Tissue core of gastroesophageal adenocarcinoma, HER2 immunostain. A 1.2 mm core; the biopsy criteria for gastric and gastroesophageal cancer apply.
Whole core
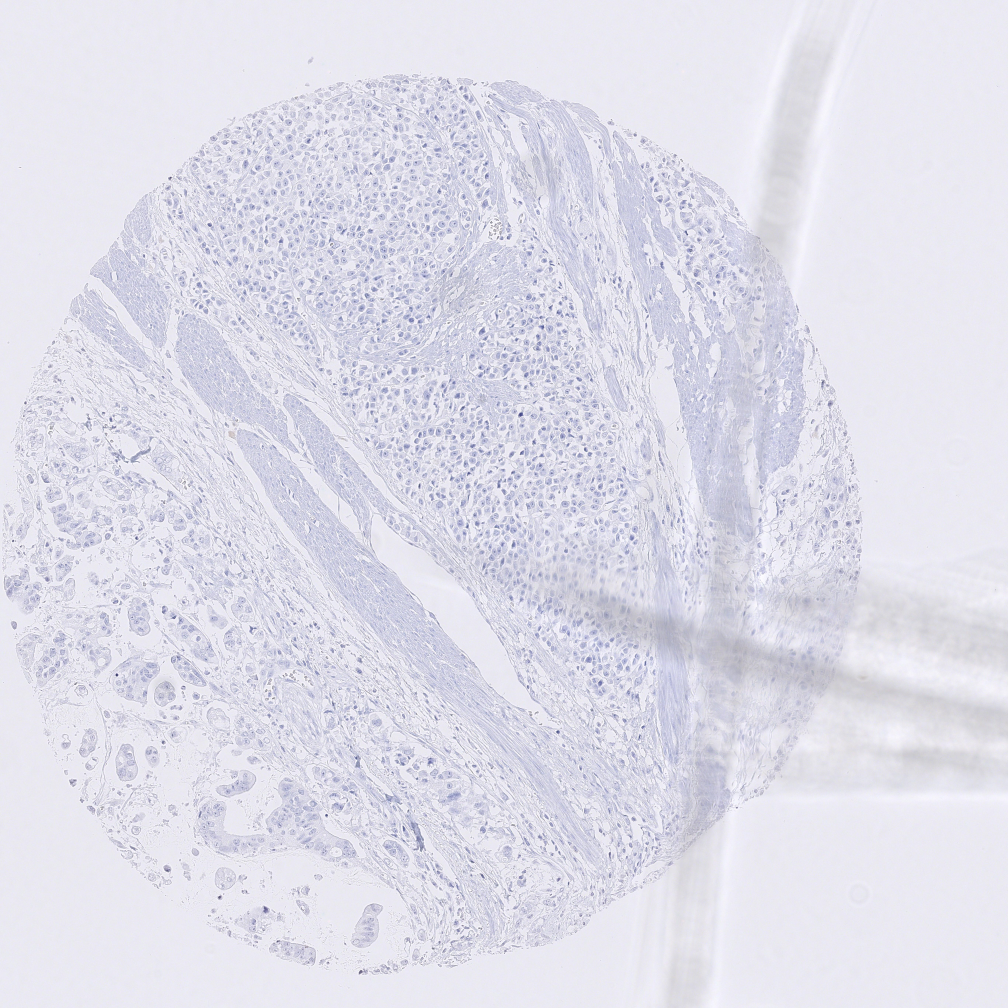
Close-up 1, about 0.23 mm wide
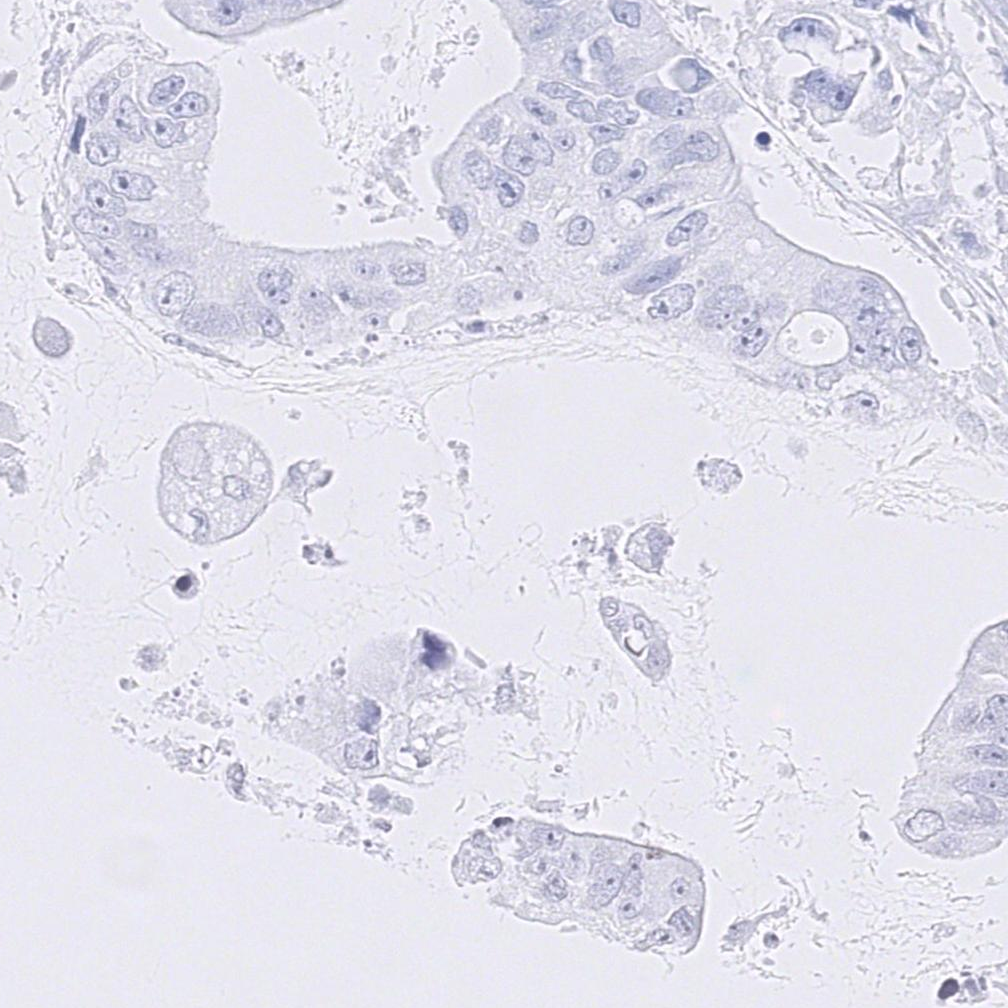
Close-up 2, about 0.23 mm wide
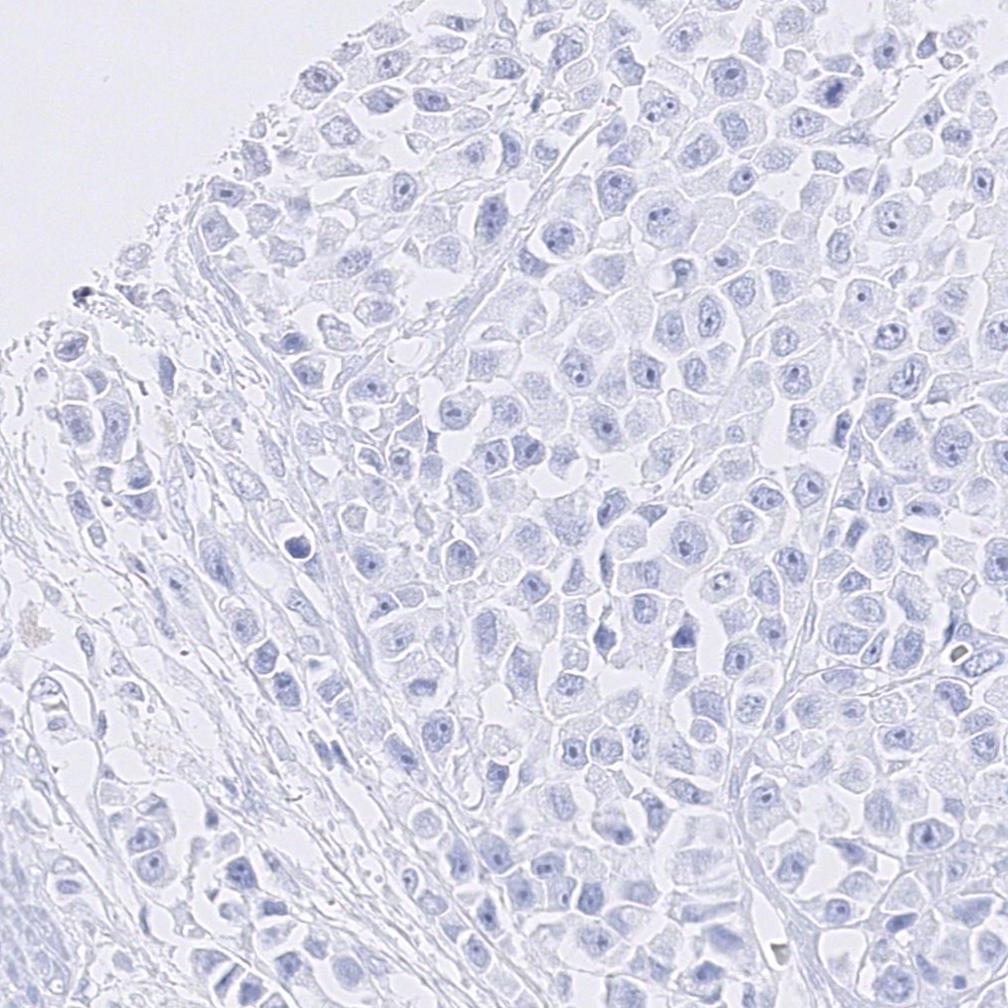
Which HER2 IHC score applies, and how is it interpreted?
HER2 IHC score 0, negative.